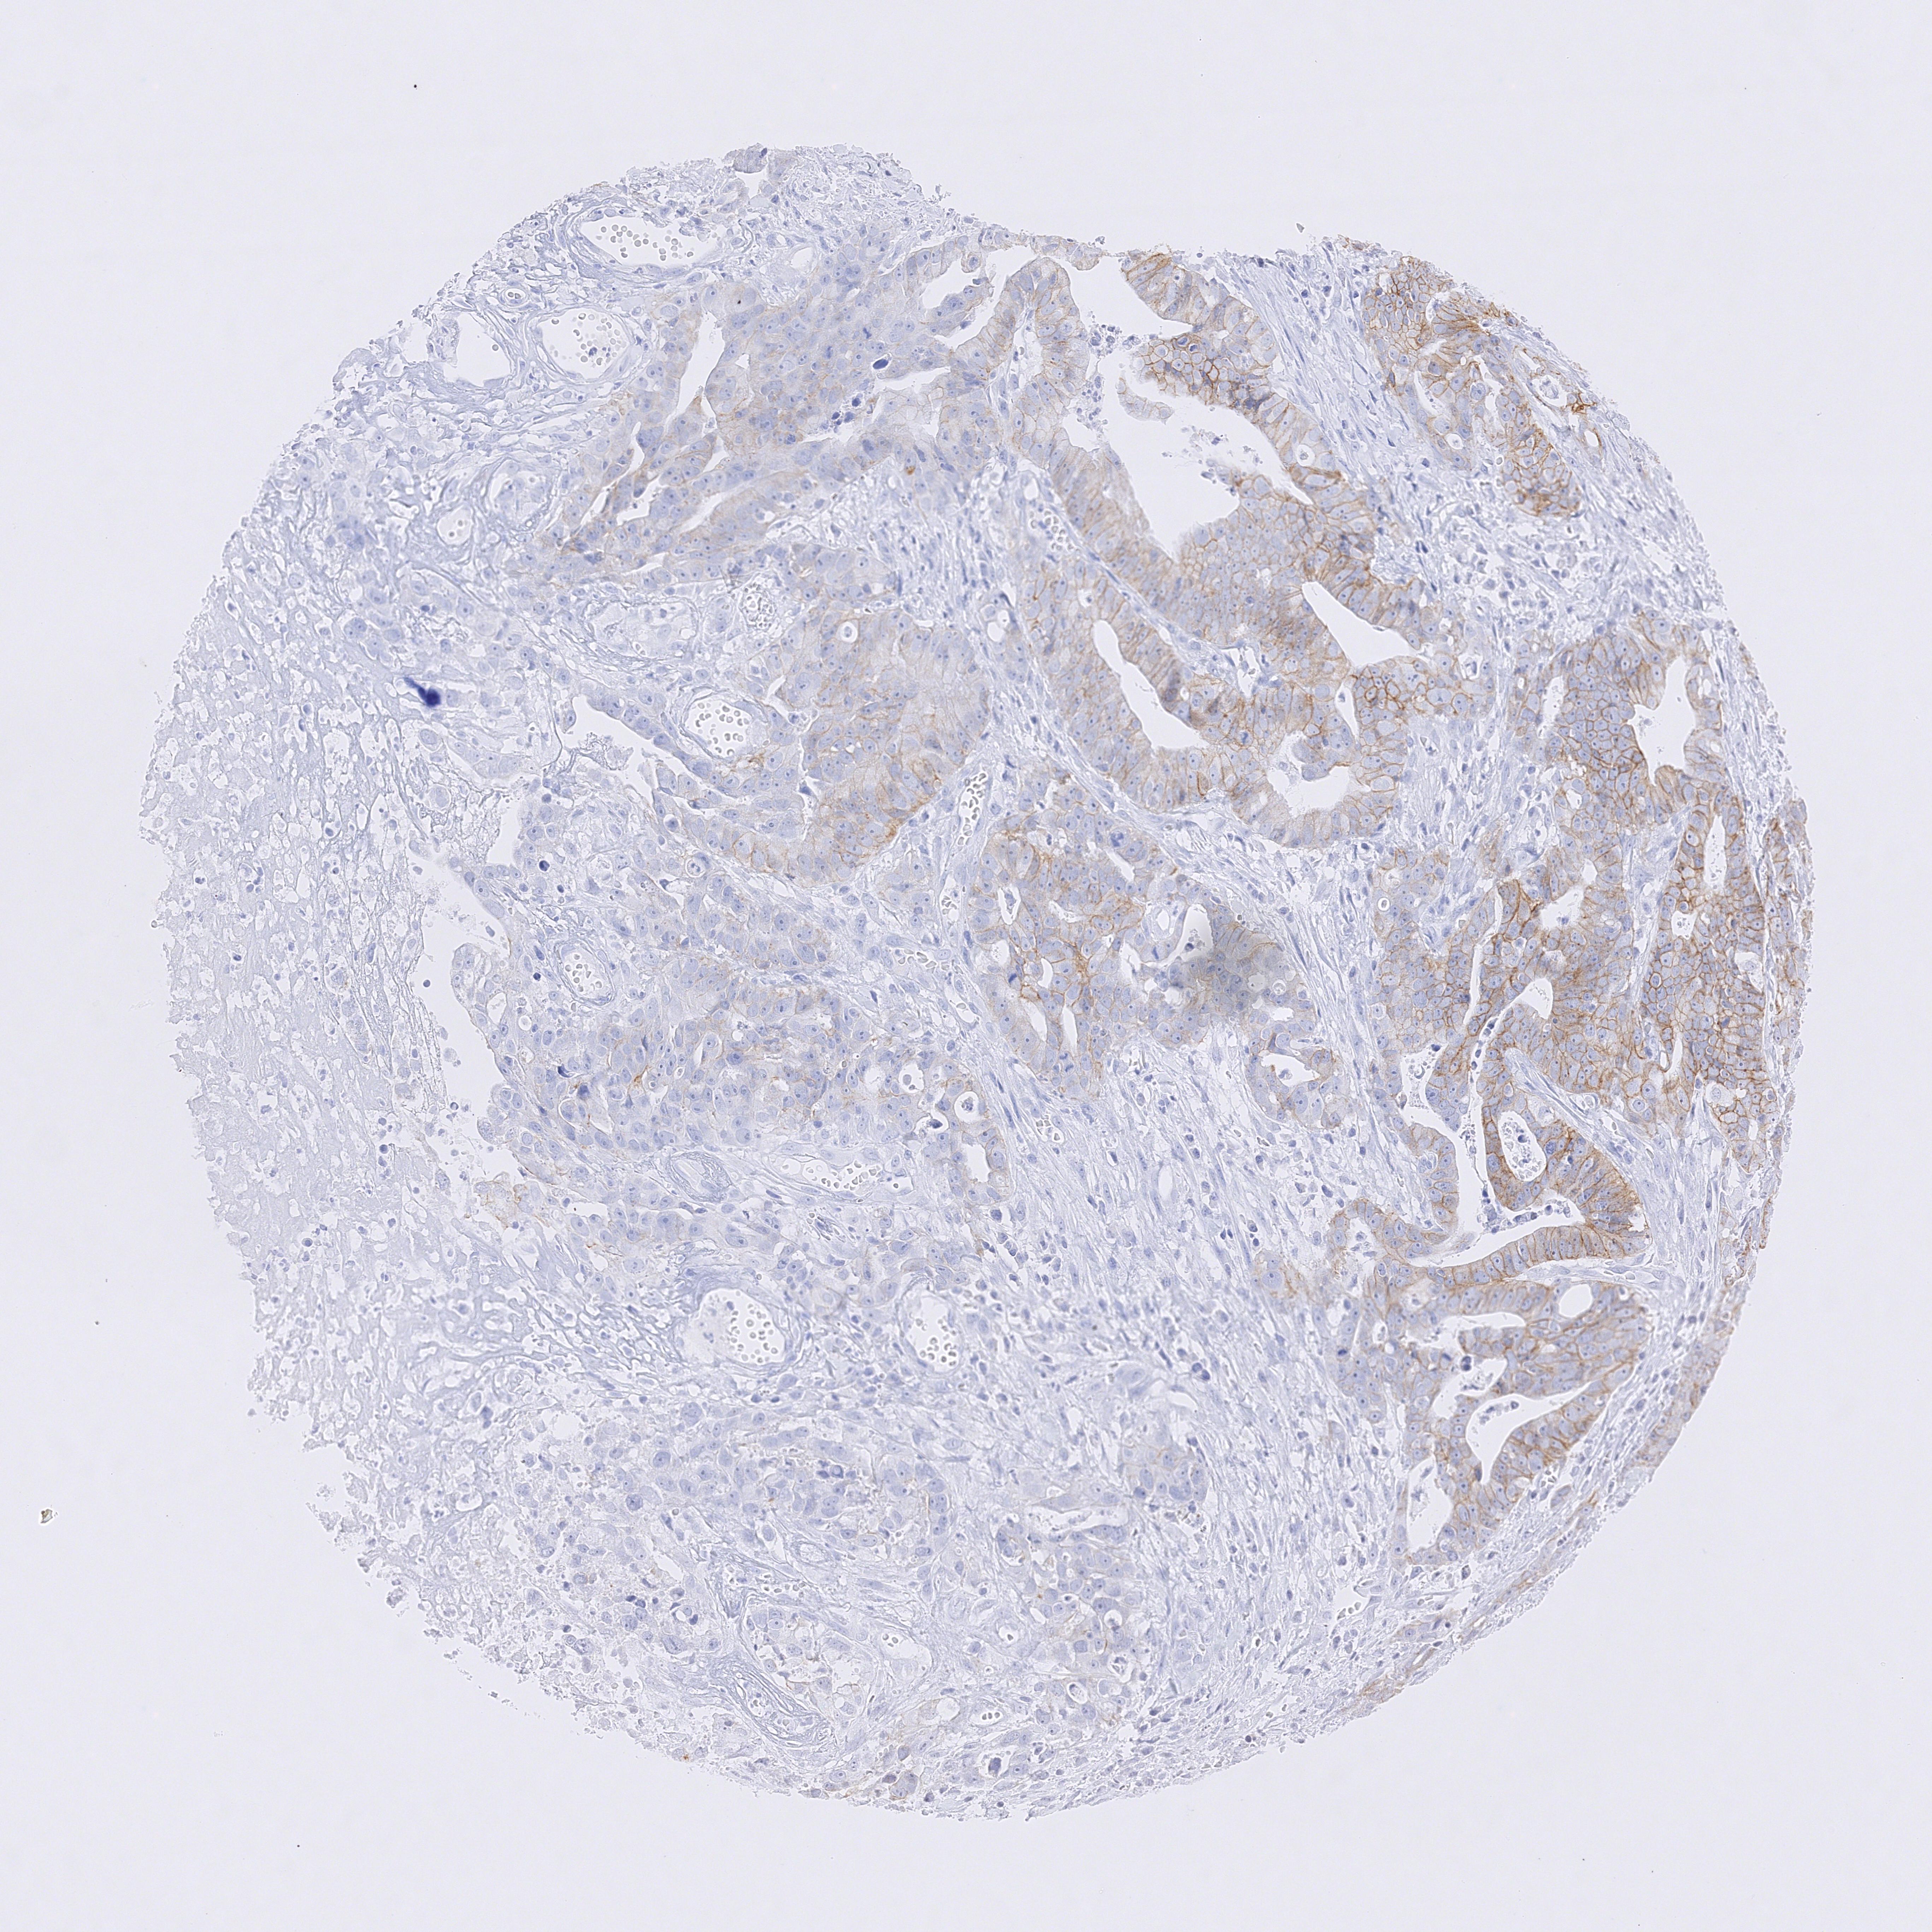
HER2 immunohistochemistry of a gastroesophageal adenocarcinoma, tissue microarray core.
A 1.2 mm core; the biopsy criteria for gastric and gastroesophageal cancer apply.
HER2 score: 2+
Interpretation: equivocal
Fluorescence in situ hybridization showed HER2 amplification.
IHC 2+ with this result gives a final HER2 status of positive.